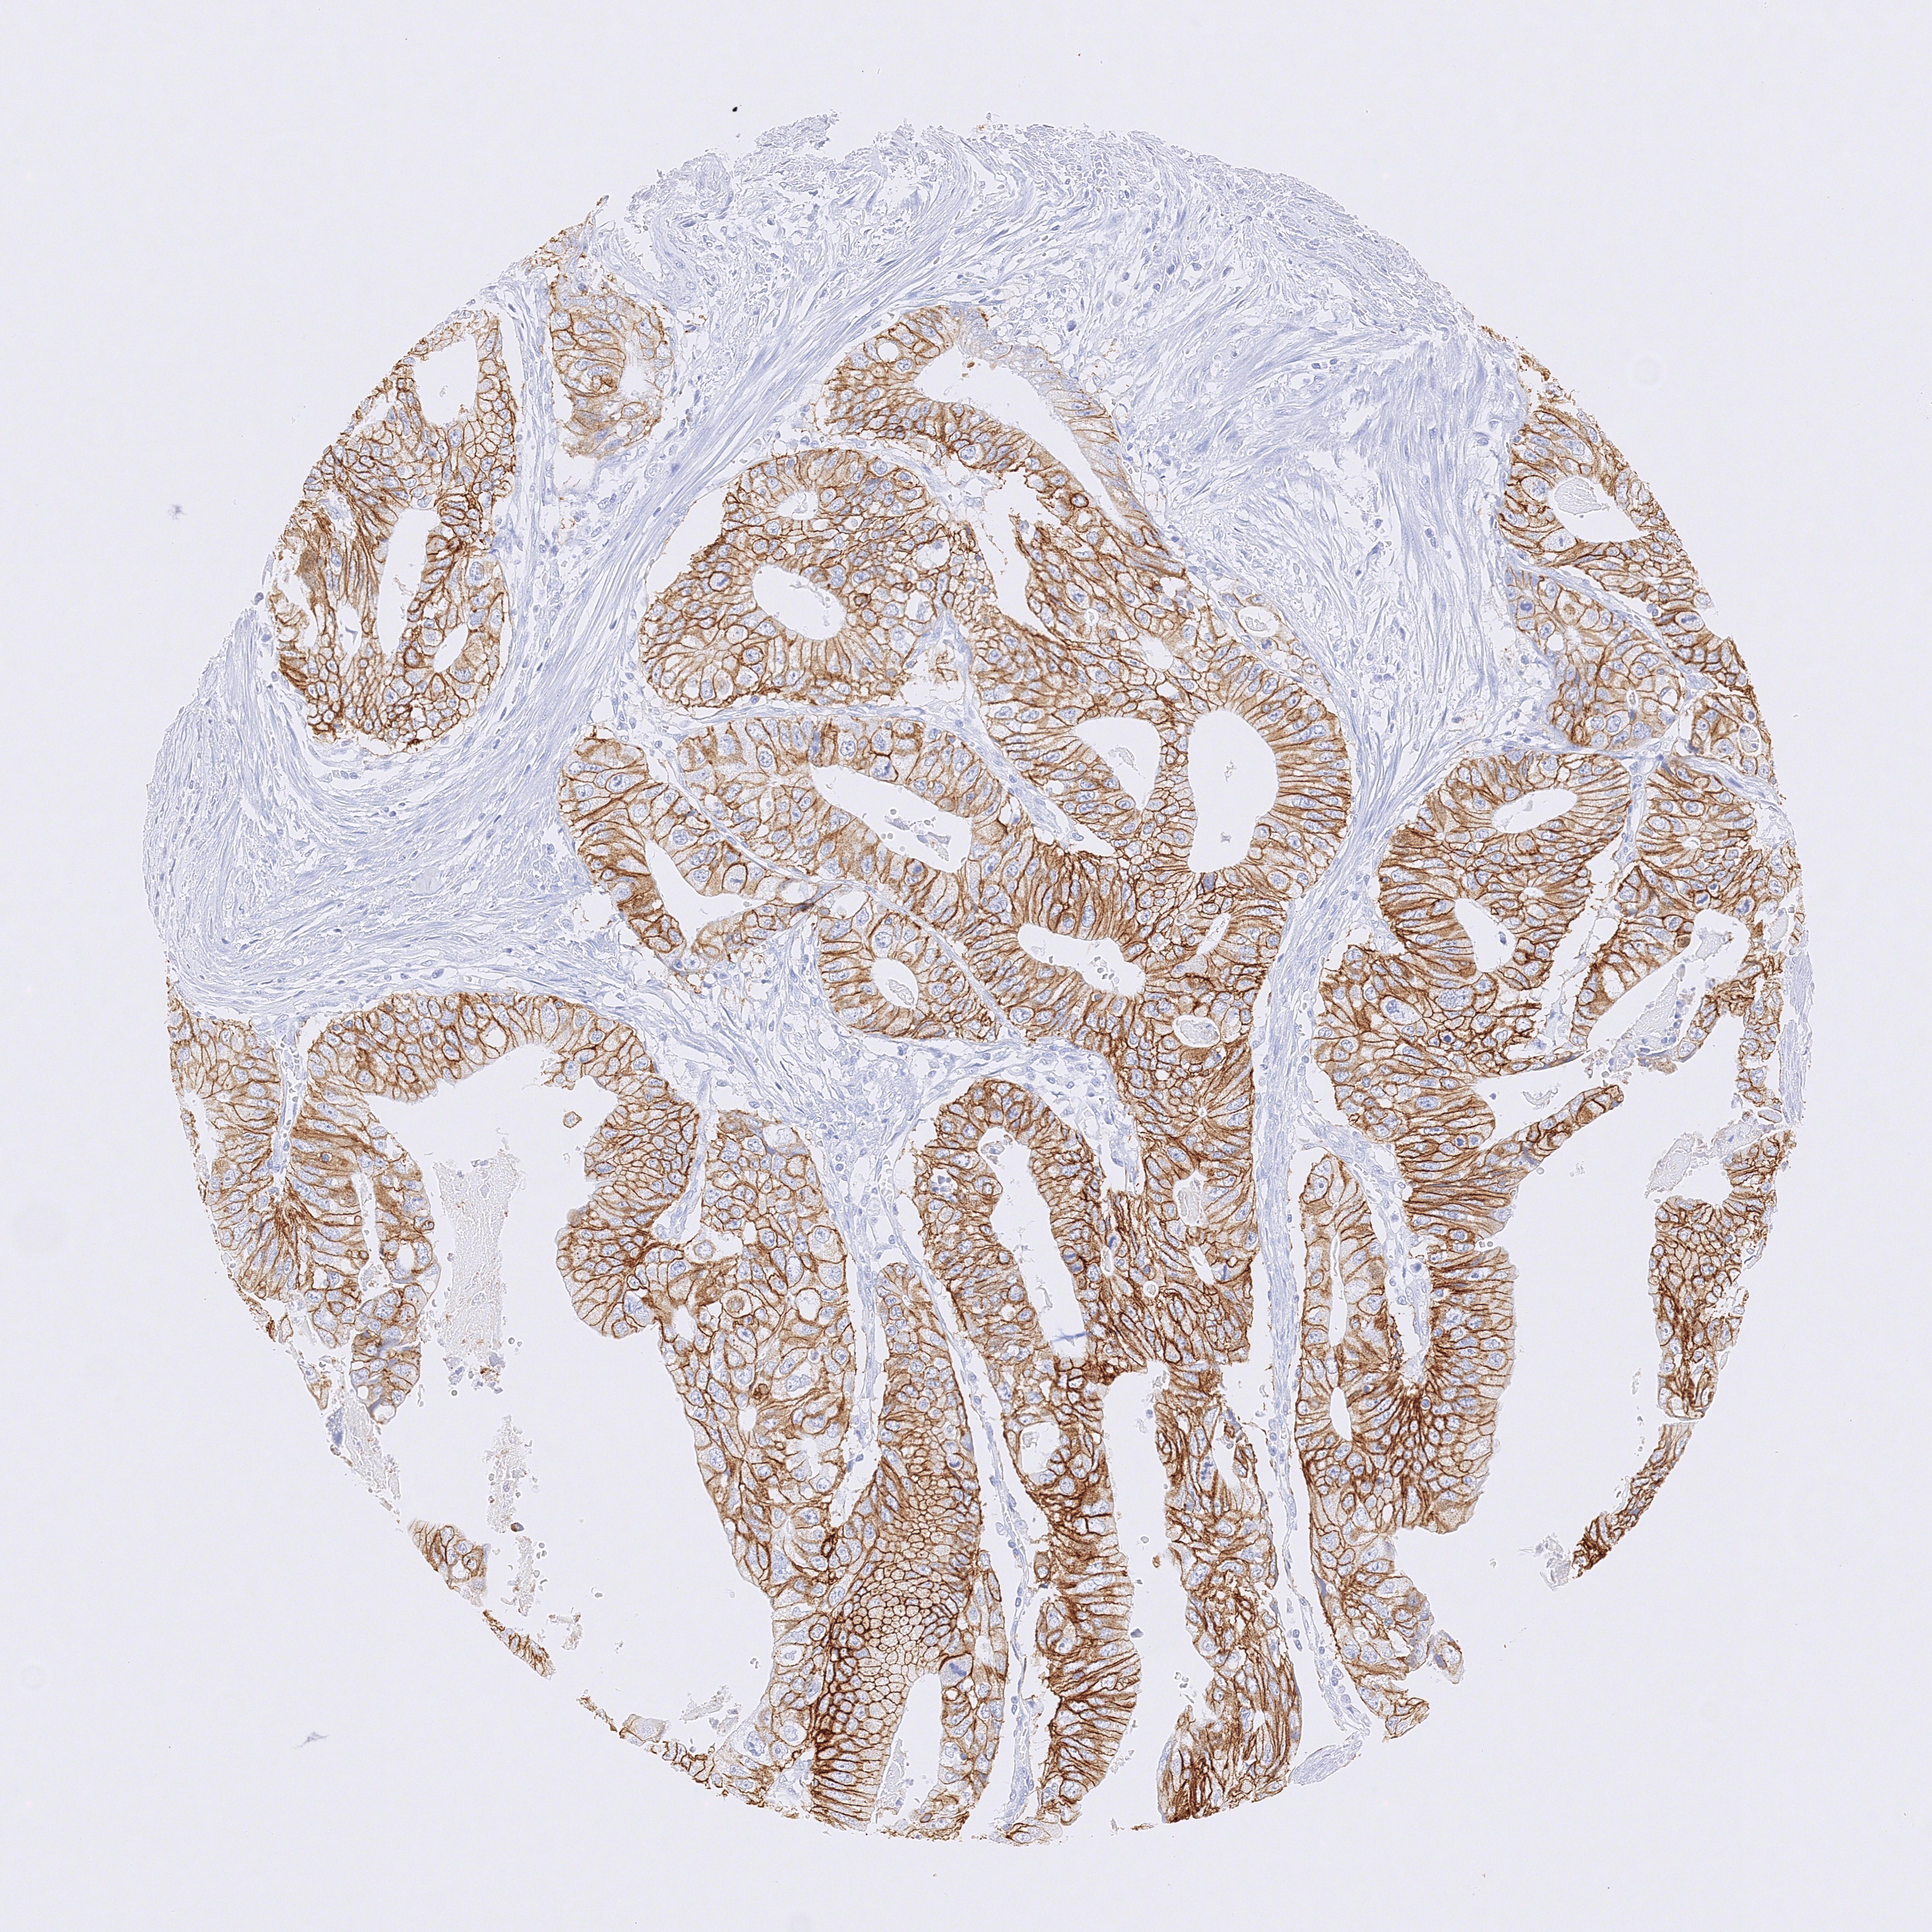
HER2 immunohistochemistry of a gastroesophageal adenocarcinoma, tissue microarray core.
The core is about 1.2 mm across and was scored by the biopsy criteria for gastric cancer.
IHC score: 3+
Interpretation: positive